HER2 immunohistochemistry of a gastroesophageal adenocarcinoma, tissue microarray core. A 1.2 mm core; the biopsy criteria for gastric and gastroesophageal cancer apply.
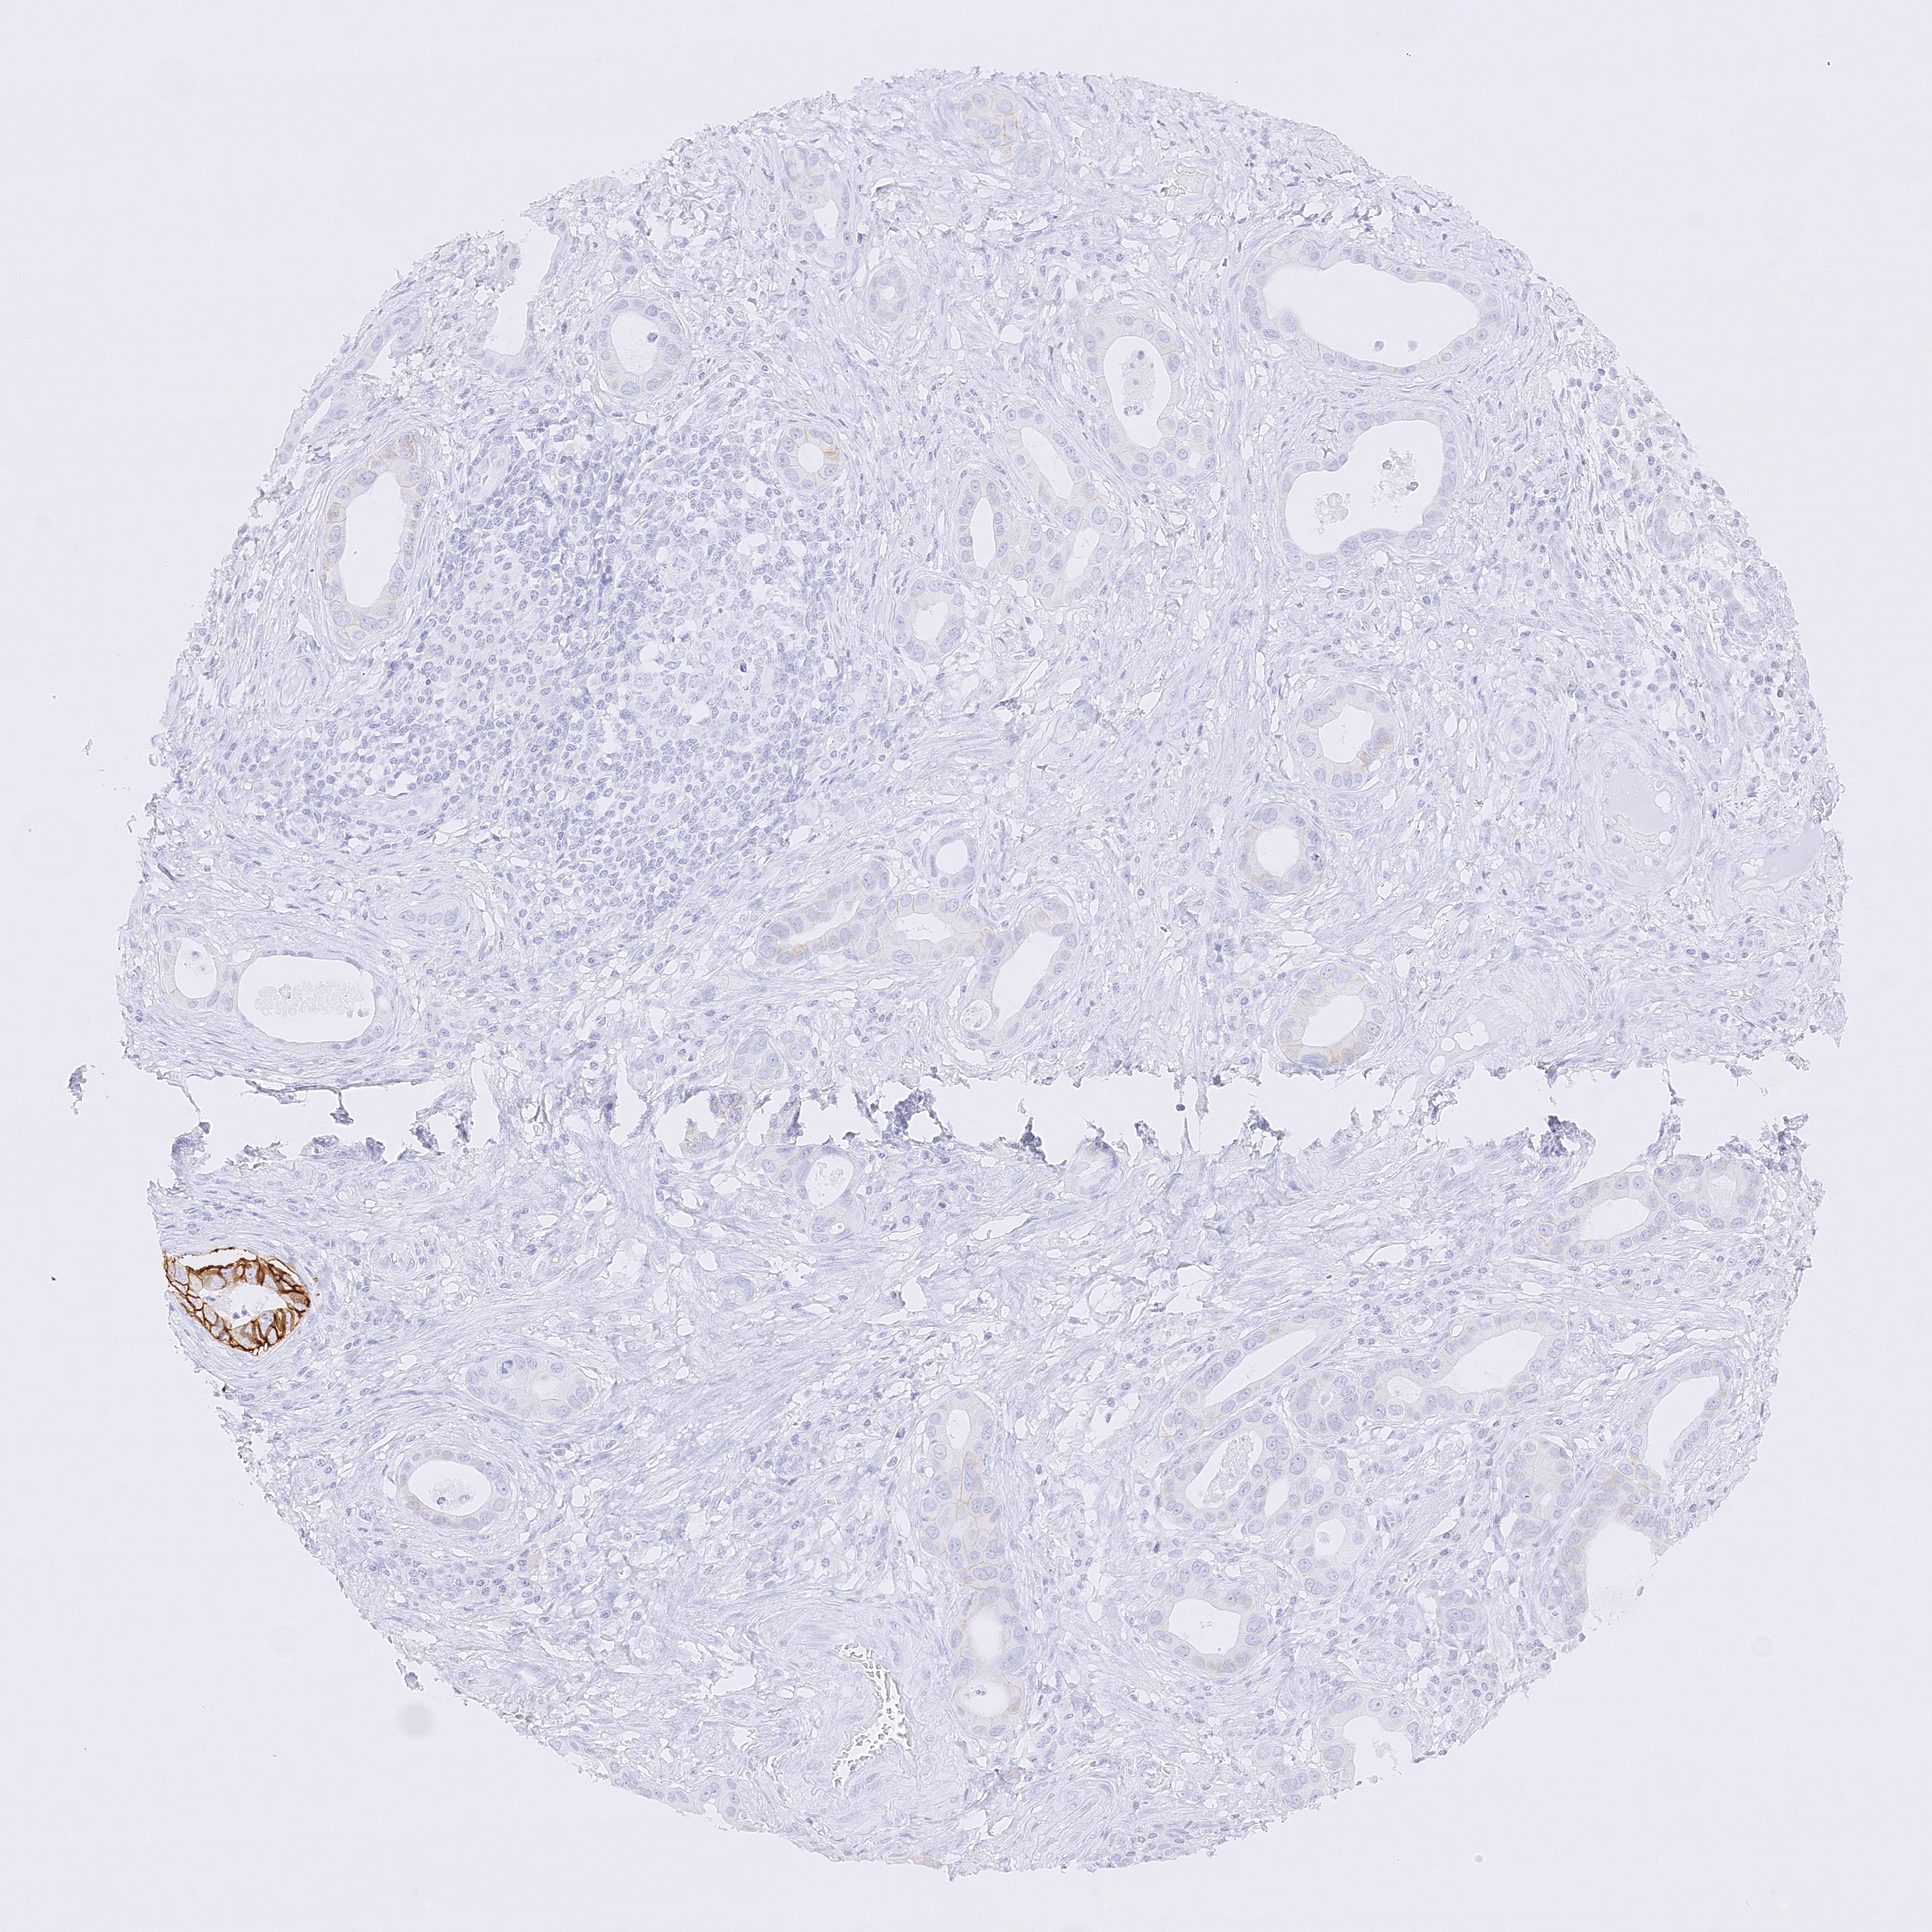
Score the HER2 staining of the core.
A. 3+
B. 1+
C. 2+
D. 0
A. 3+